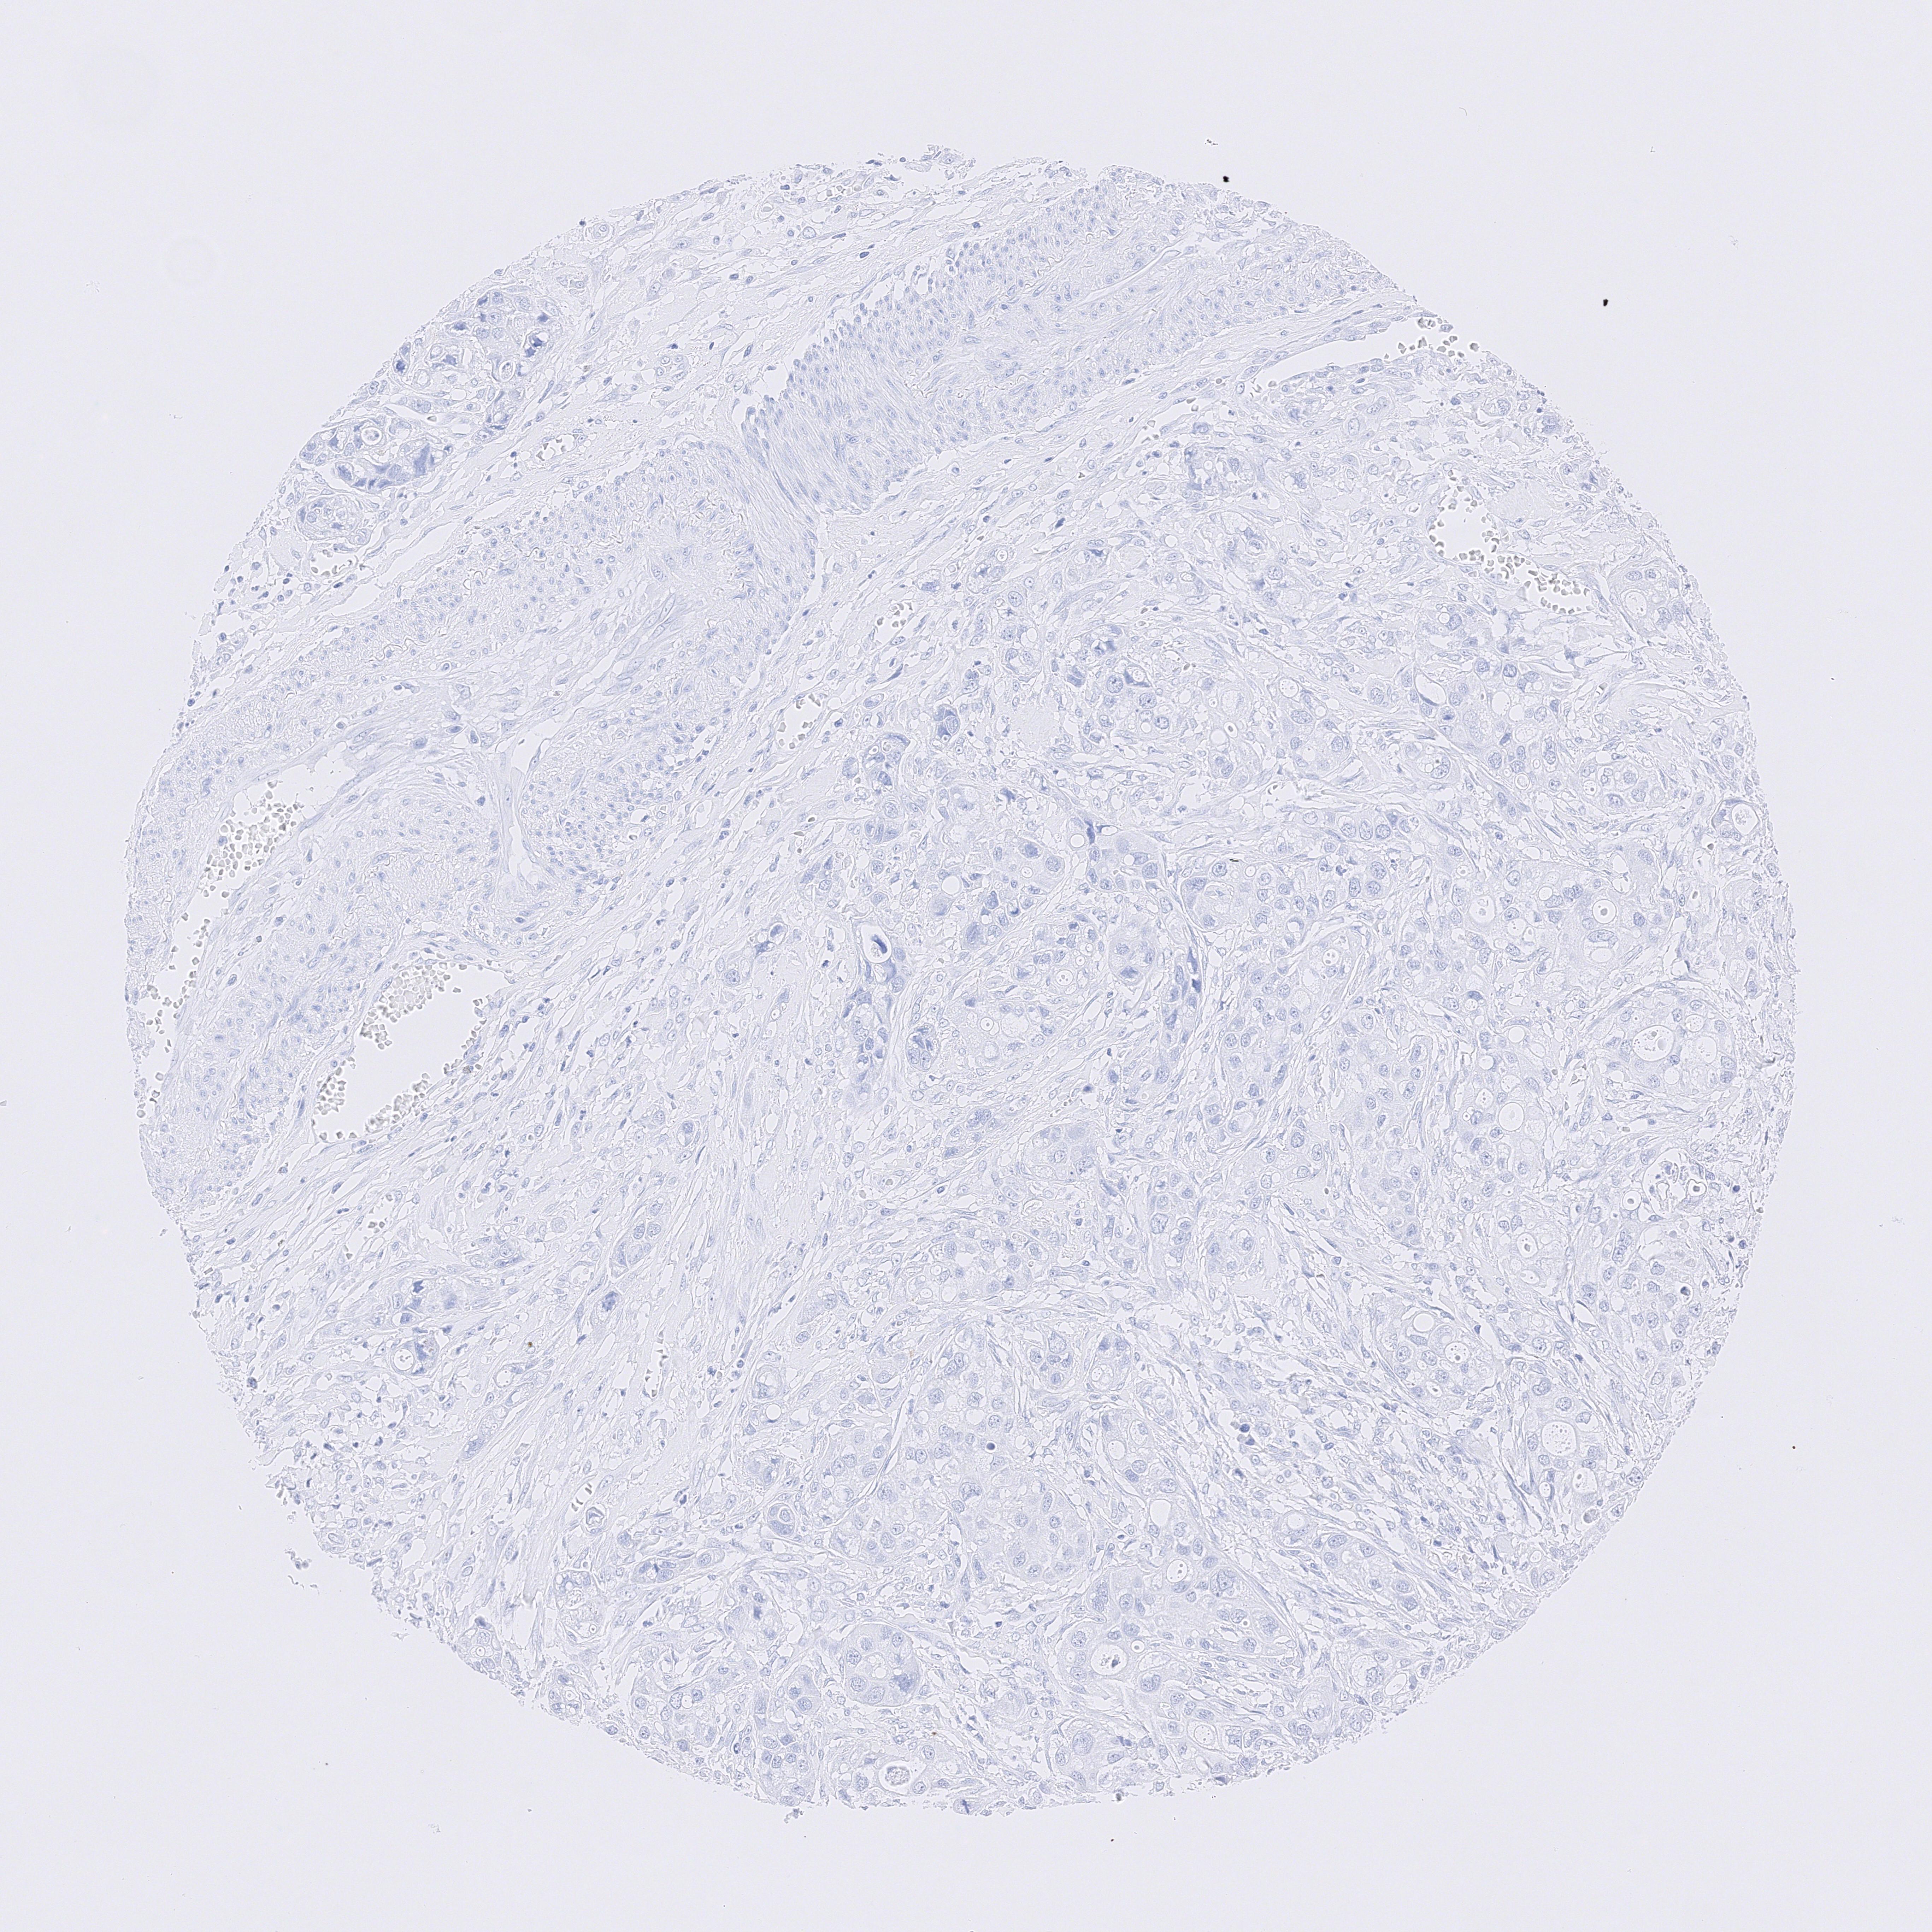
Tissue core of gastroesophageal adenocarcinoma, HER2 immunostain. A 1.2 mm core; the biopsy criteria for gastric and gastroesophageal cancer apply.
{"her2_score": "0", "interpretation": "negative"}